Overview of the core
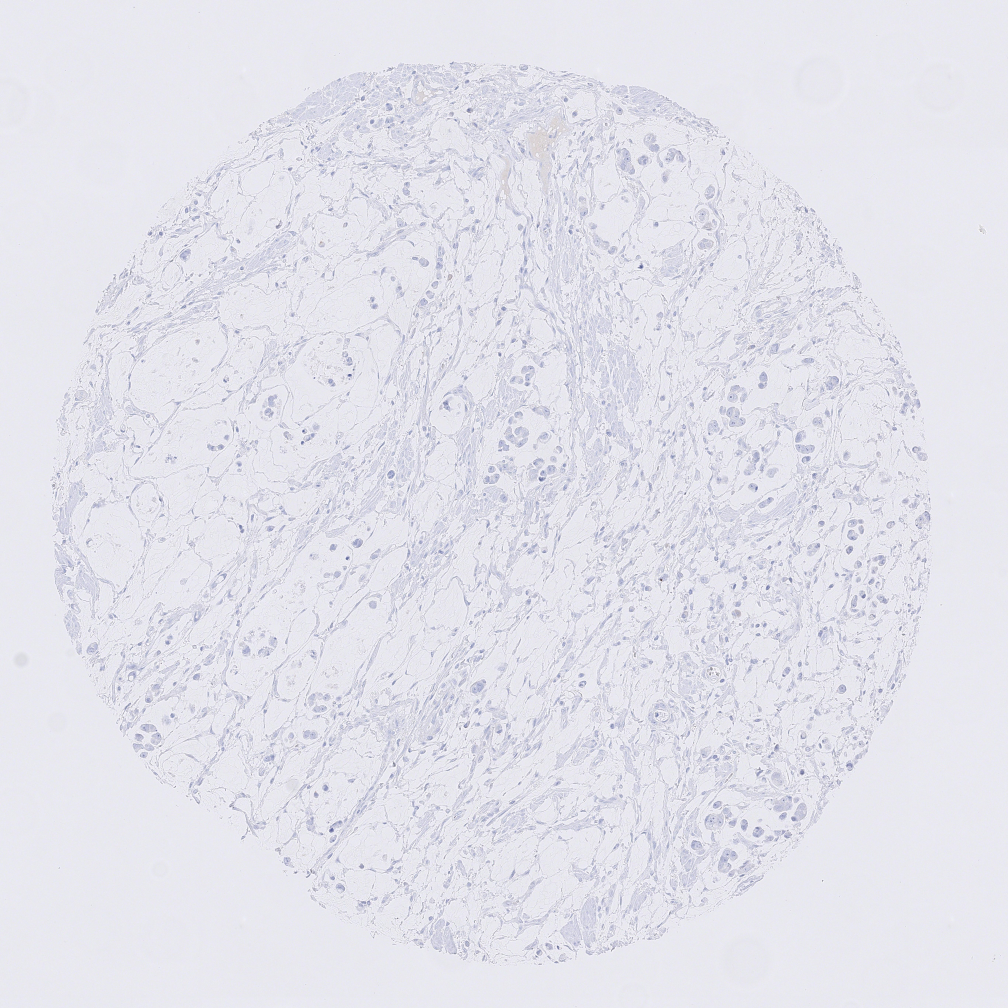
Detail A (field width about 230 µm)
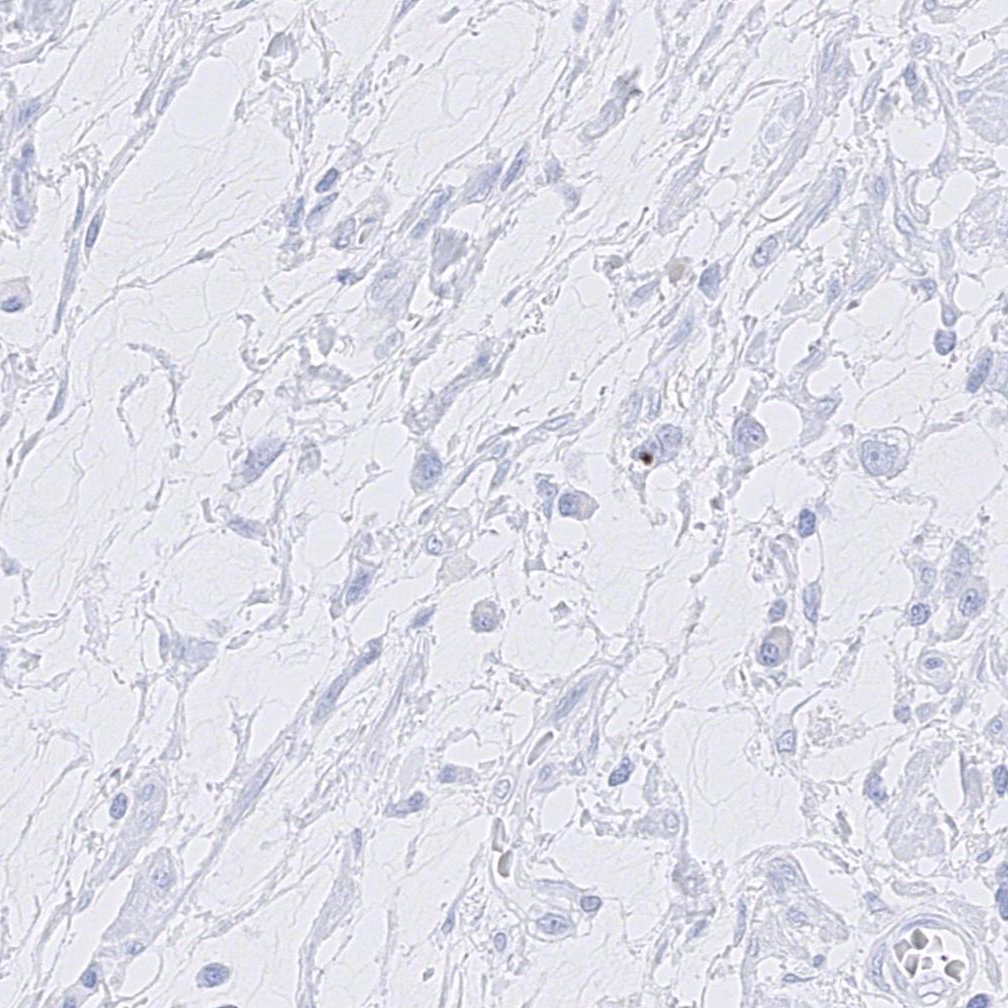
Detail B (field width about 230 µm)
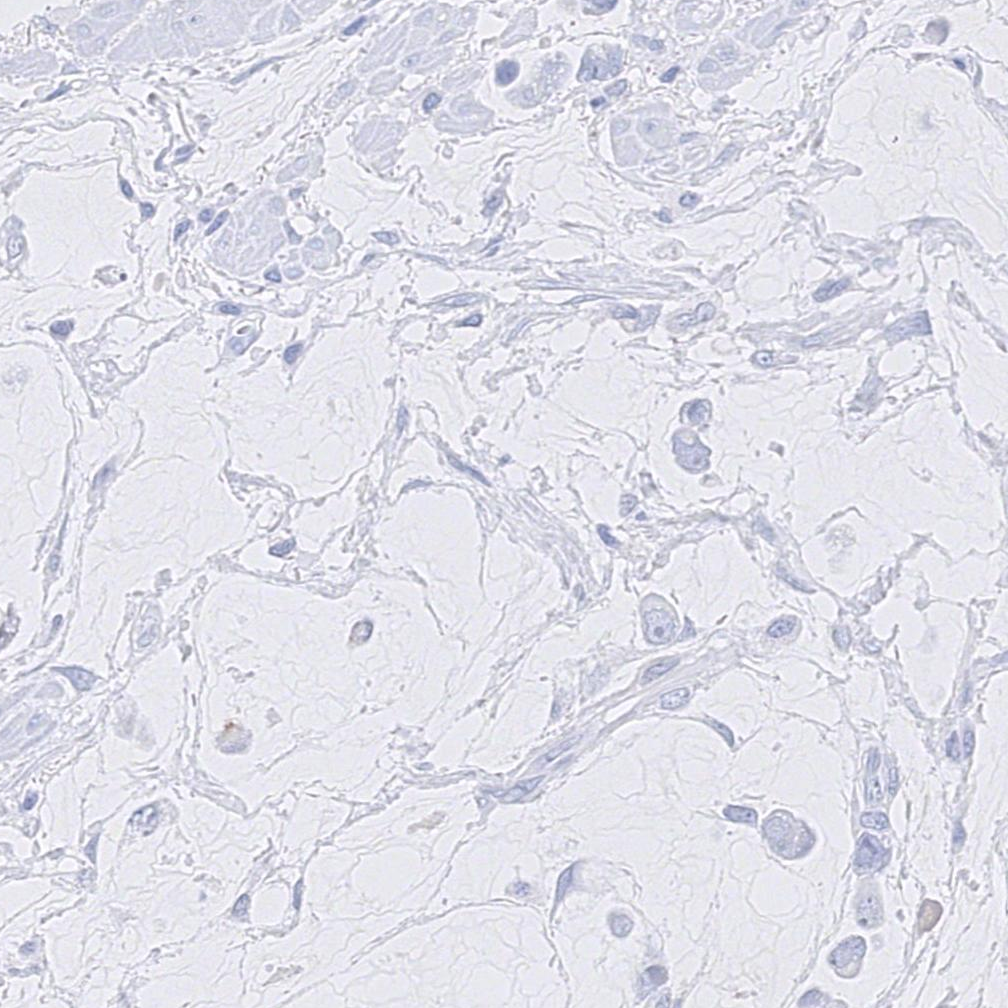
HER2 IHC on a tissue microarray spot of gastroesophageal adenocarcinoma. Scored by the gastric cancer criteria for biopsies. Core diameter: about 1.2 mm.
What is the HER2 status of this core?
The core is HER2-negative.